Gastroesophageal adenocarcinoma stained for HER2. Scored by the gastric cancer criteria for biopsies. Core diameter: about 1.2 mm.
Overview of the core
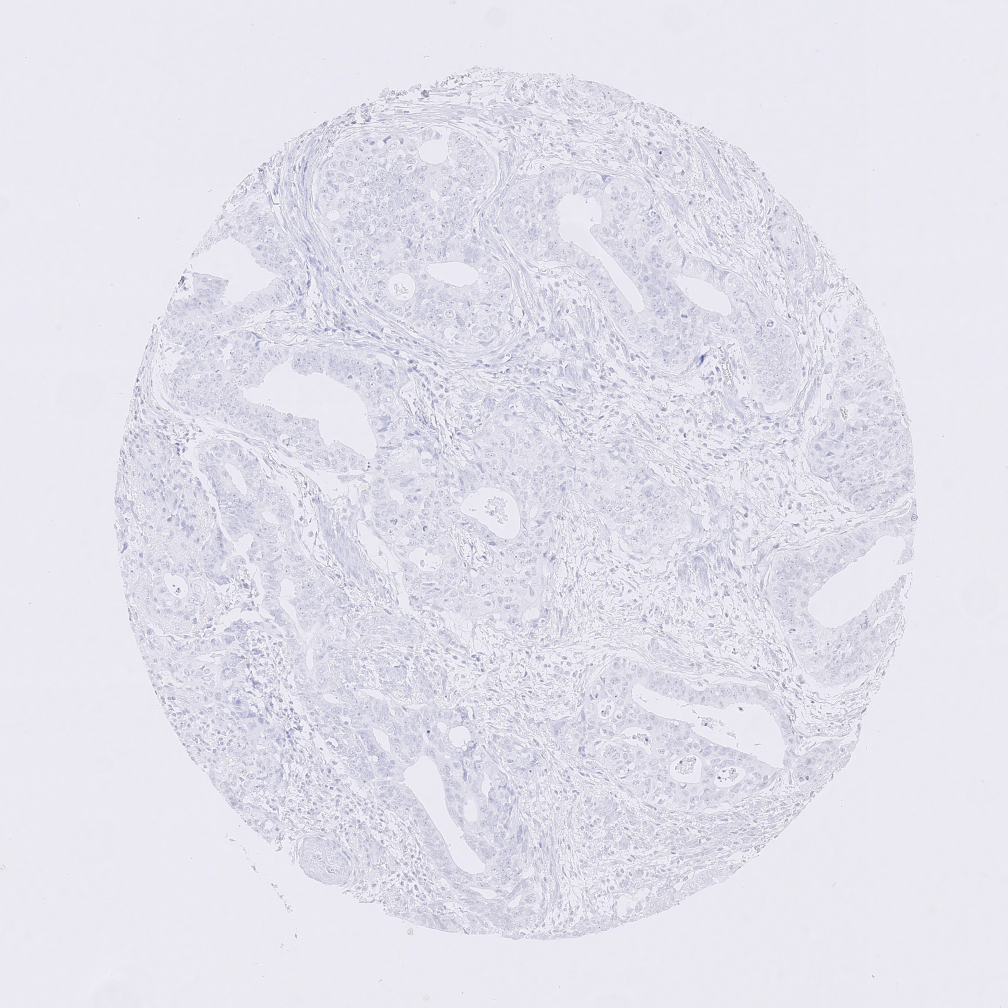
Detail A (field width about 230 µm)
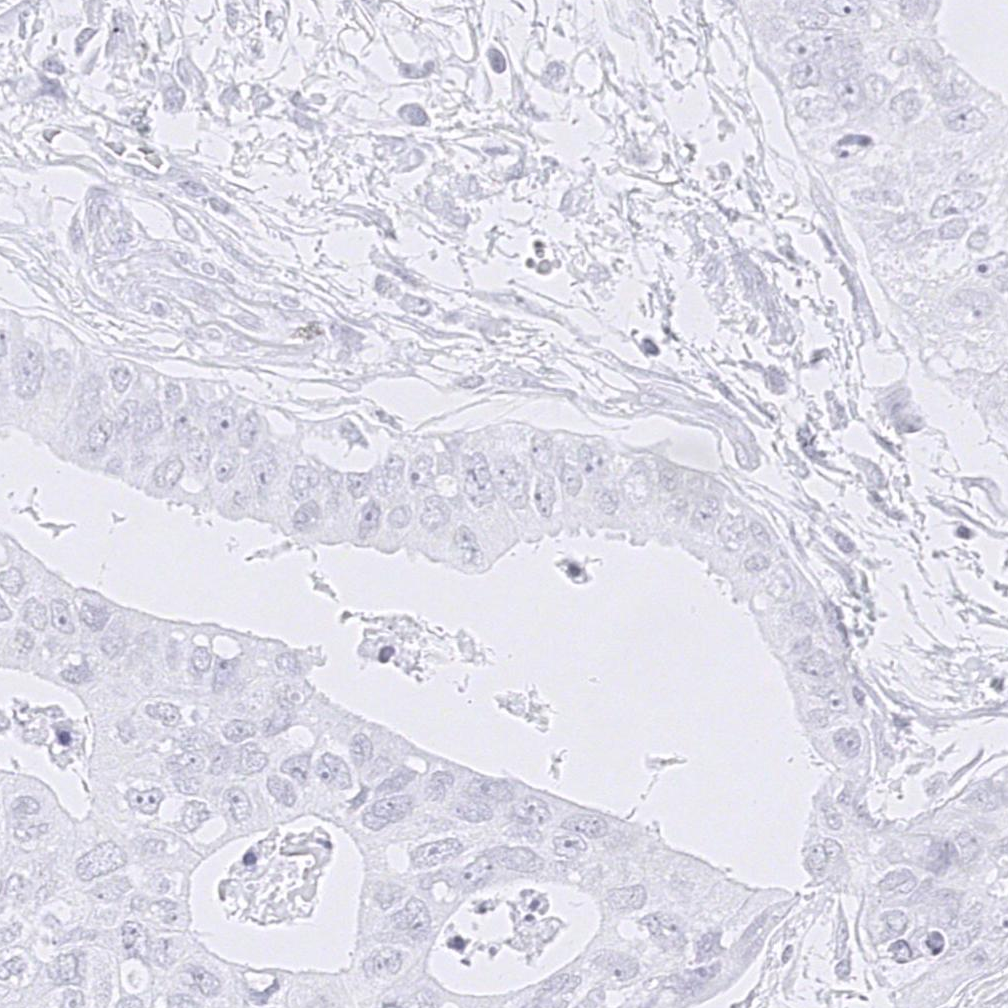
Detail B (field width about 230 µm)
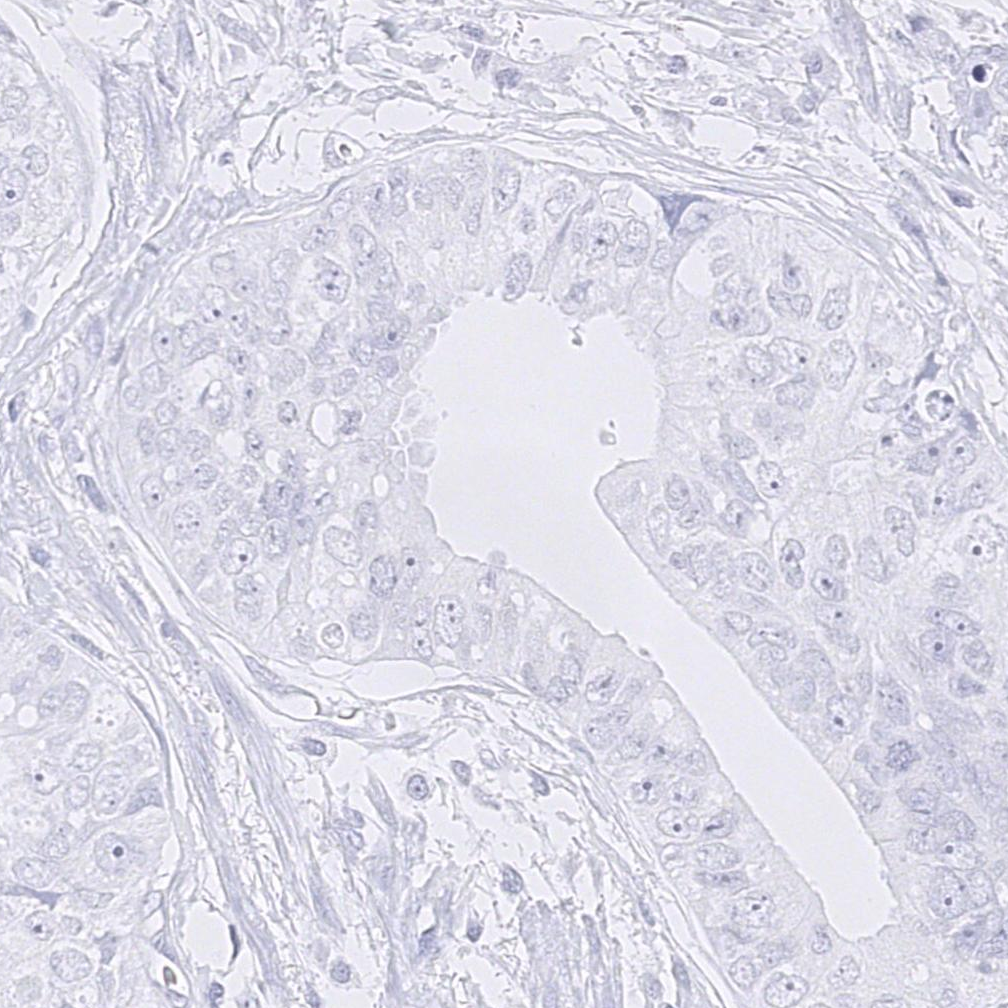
IHC score: 0
Interpretation: negative